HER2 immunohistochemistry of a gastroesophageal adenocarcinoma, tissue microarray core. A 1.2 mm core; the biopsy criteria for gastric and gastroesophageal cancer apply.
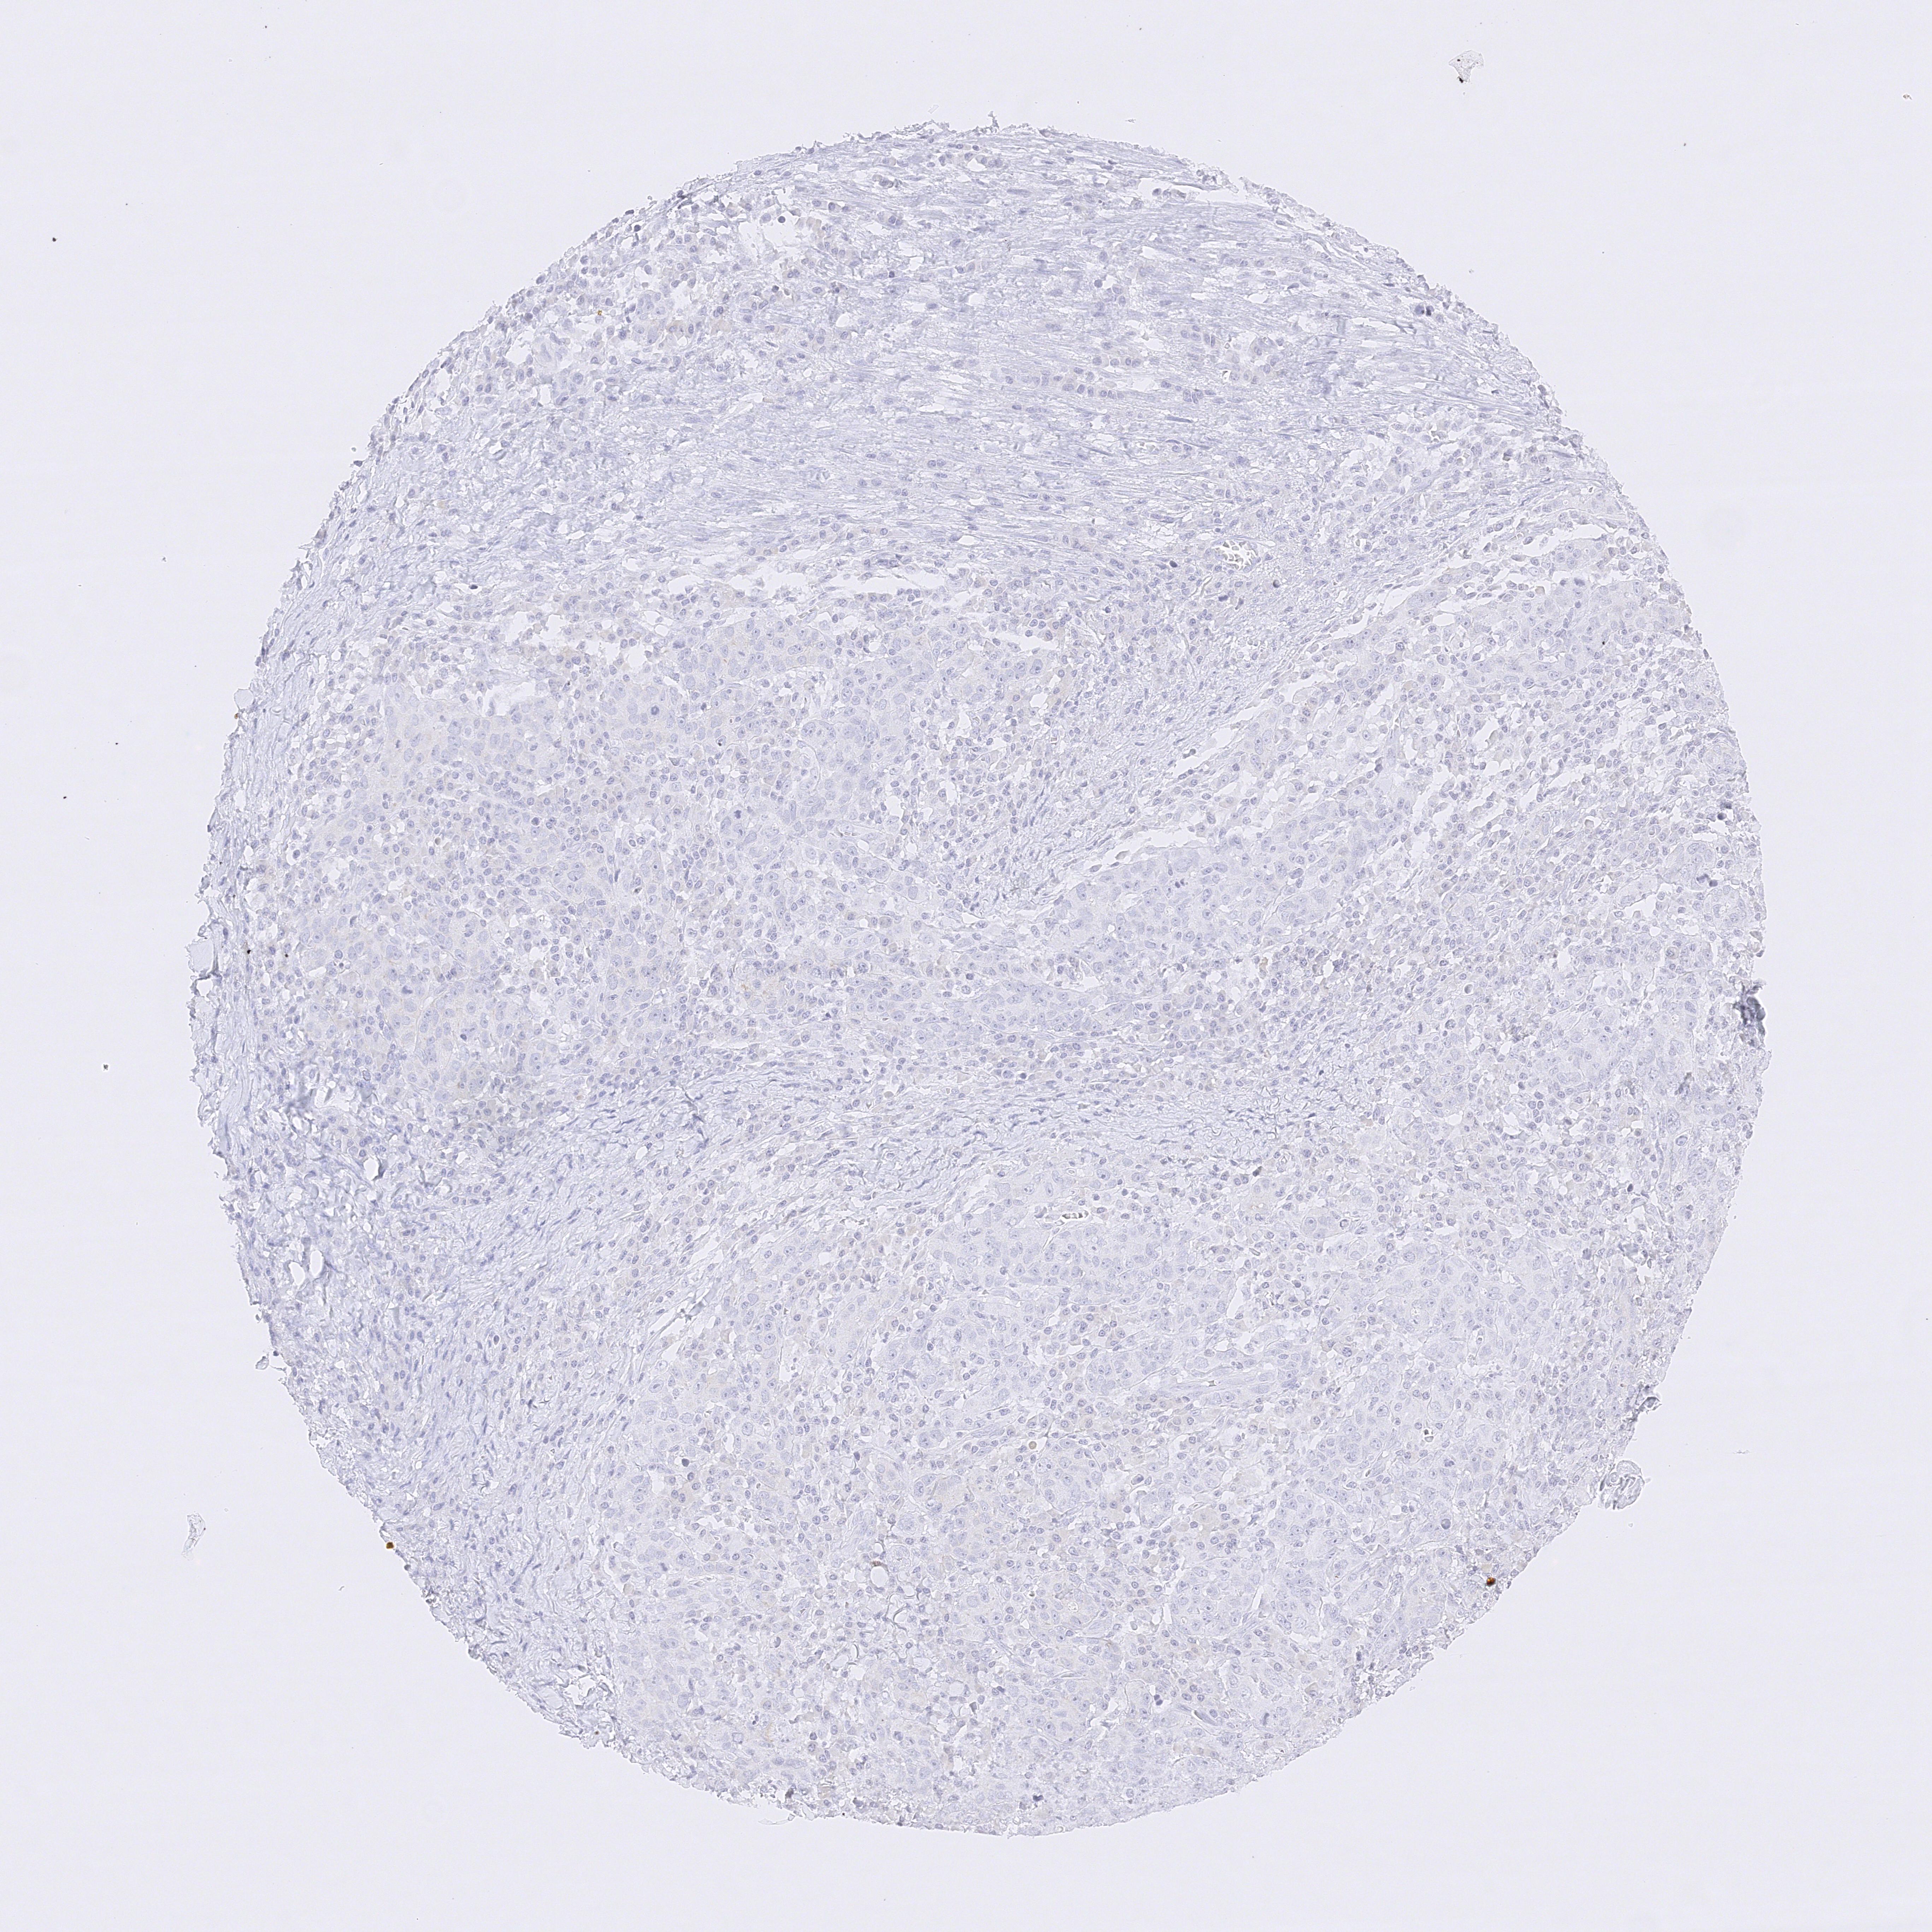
{"her2_score": "0", "interpretation": "negative"}